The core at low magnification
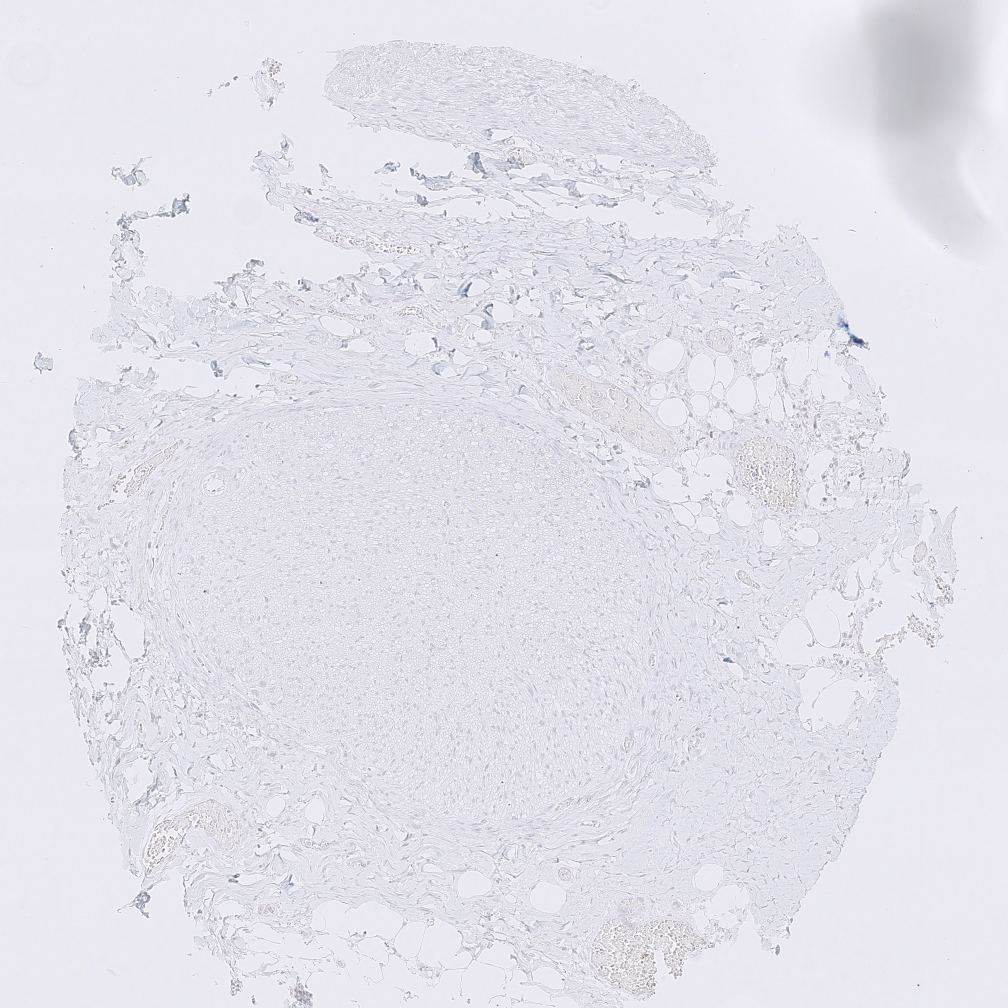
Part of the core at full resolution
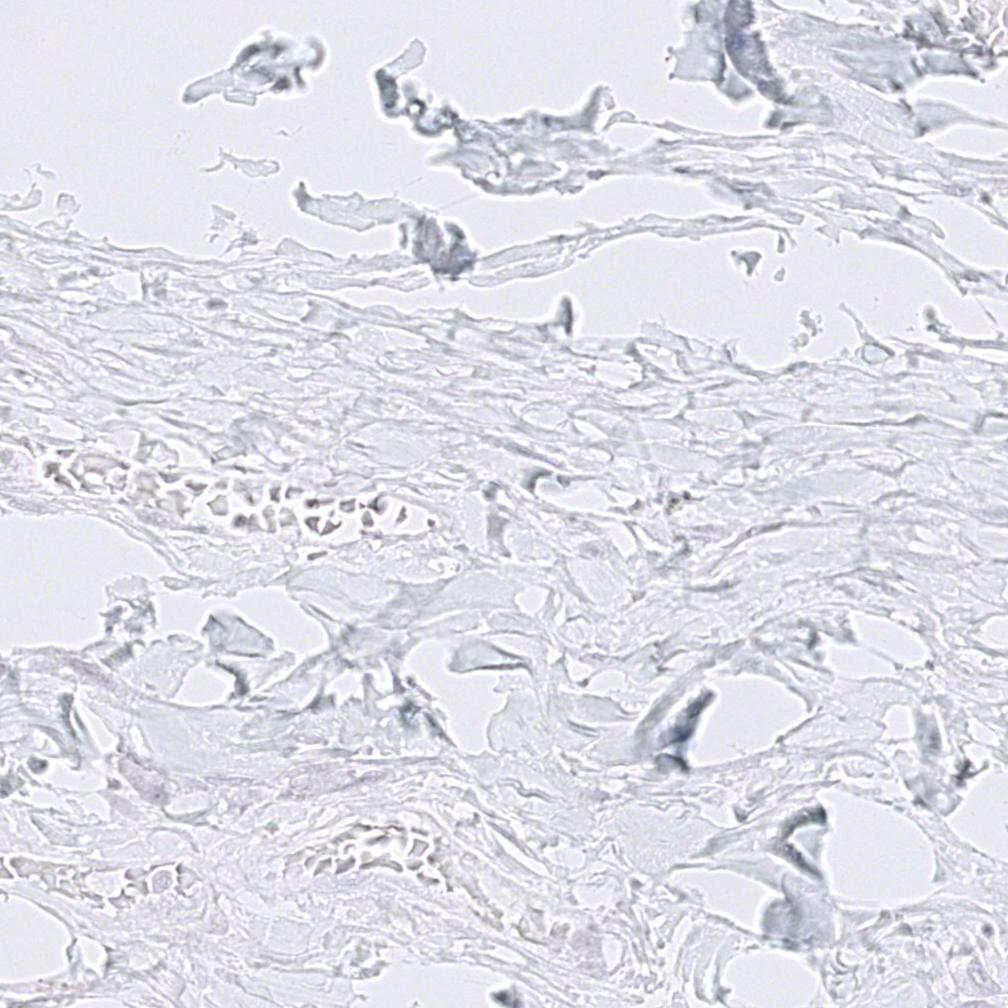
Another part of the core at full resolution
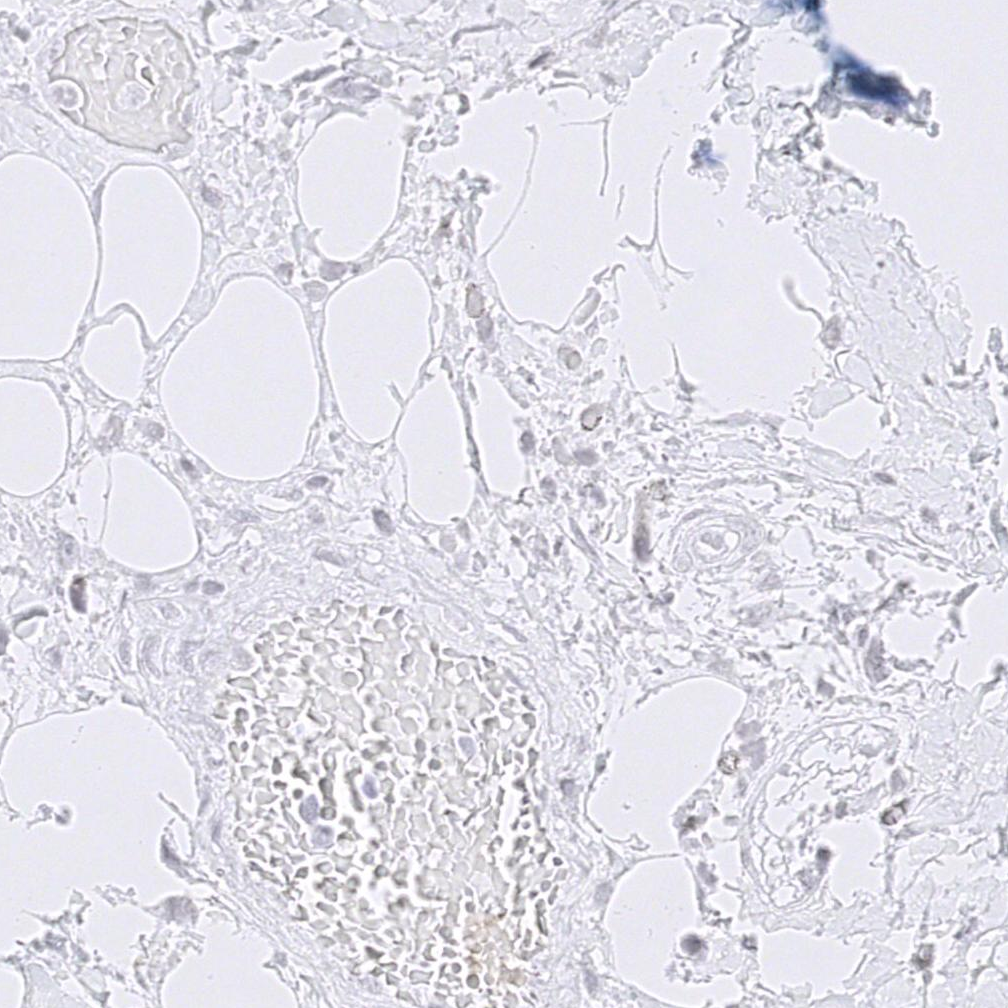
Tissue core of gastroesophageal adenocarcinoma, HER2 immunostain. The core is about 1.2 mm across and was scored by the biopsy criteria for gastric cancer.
HER2 IHC score: 0, negative. This score means no membrane staining, or staining in fewer than 5 tumor cells.